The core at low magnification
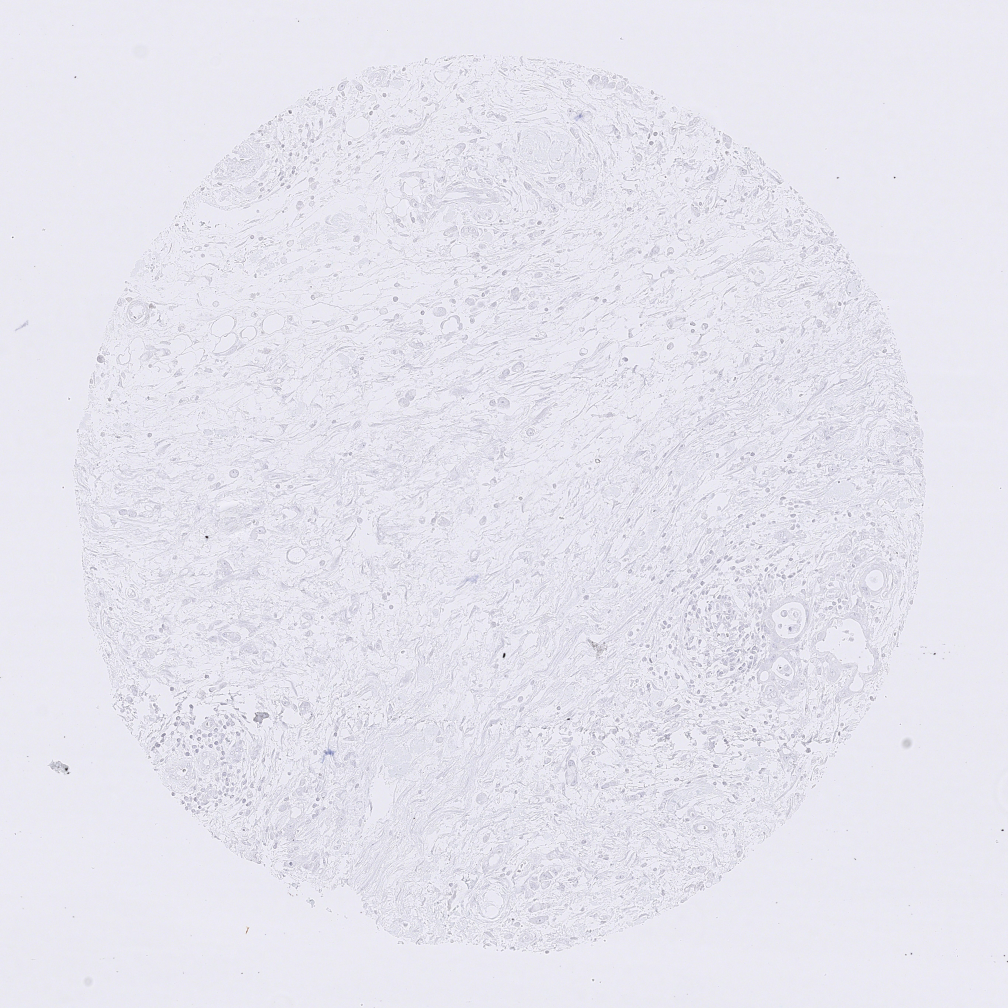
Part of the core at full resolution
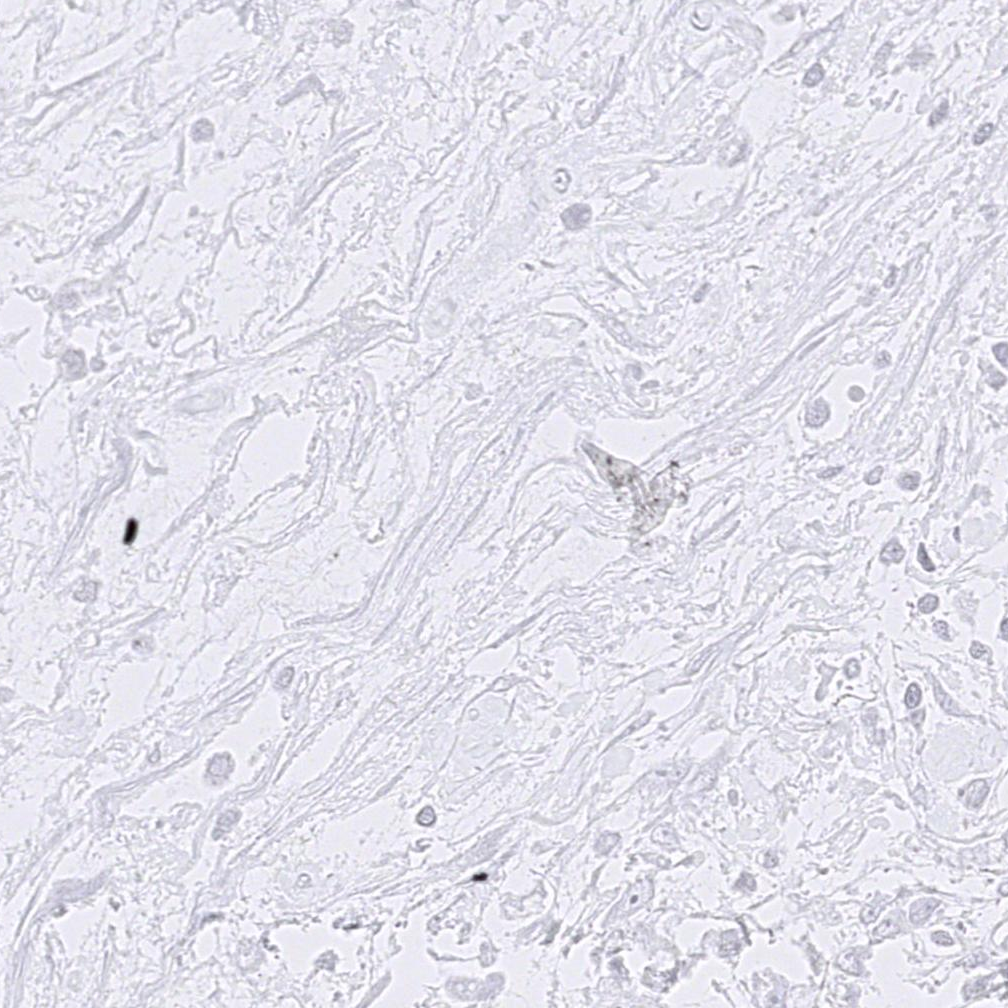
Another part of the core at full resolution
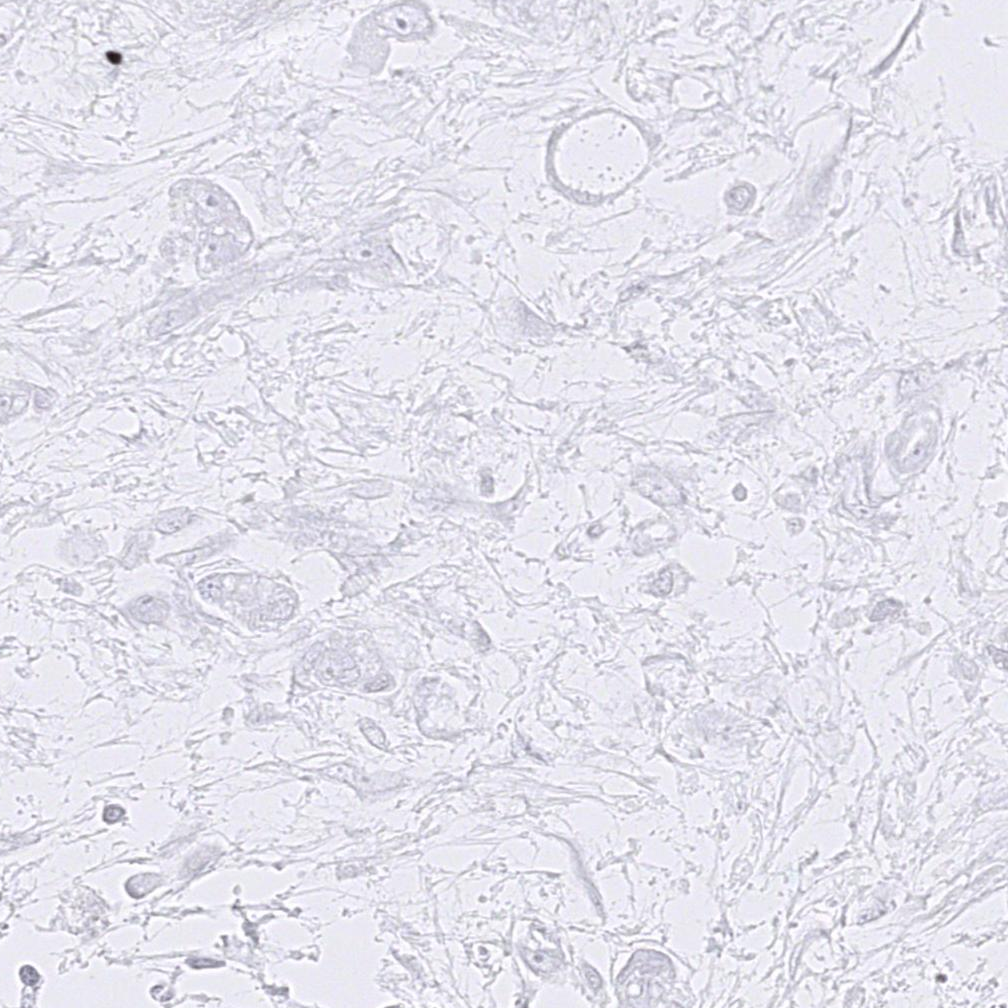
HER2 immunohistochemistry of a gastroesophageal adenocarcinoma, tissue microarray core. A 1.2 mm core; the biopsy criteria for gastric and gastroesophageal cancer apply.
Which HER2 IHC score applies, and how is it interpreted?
Score 0, which is negative.